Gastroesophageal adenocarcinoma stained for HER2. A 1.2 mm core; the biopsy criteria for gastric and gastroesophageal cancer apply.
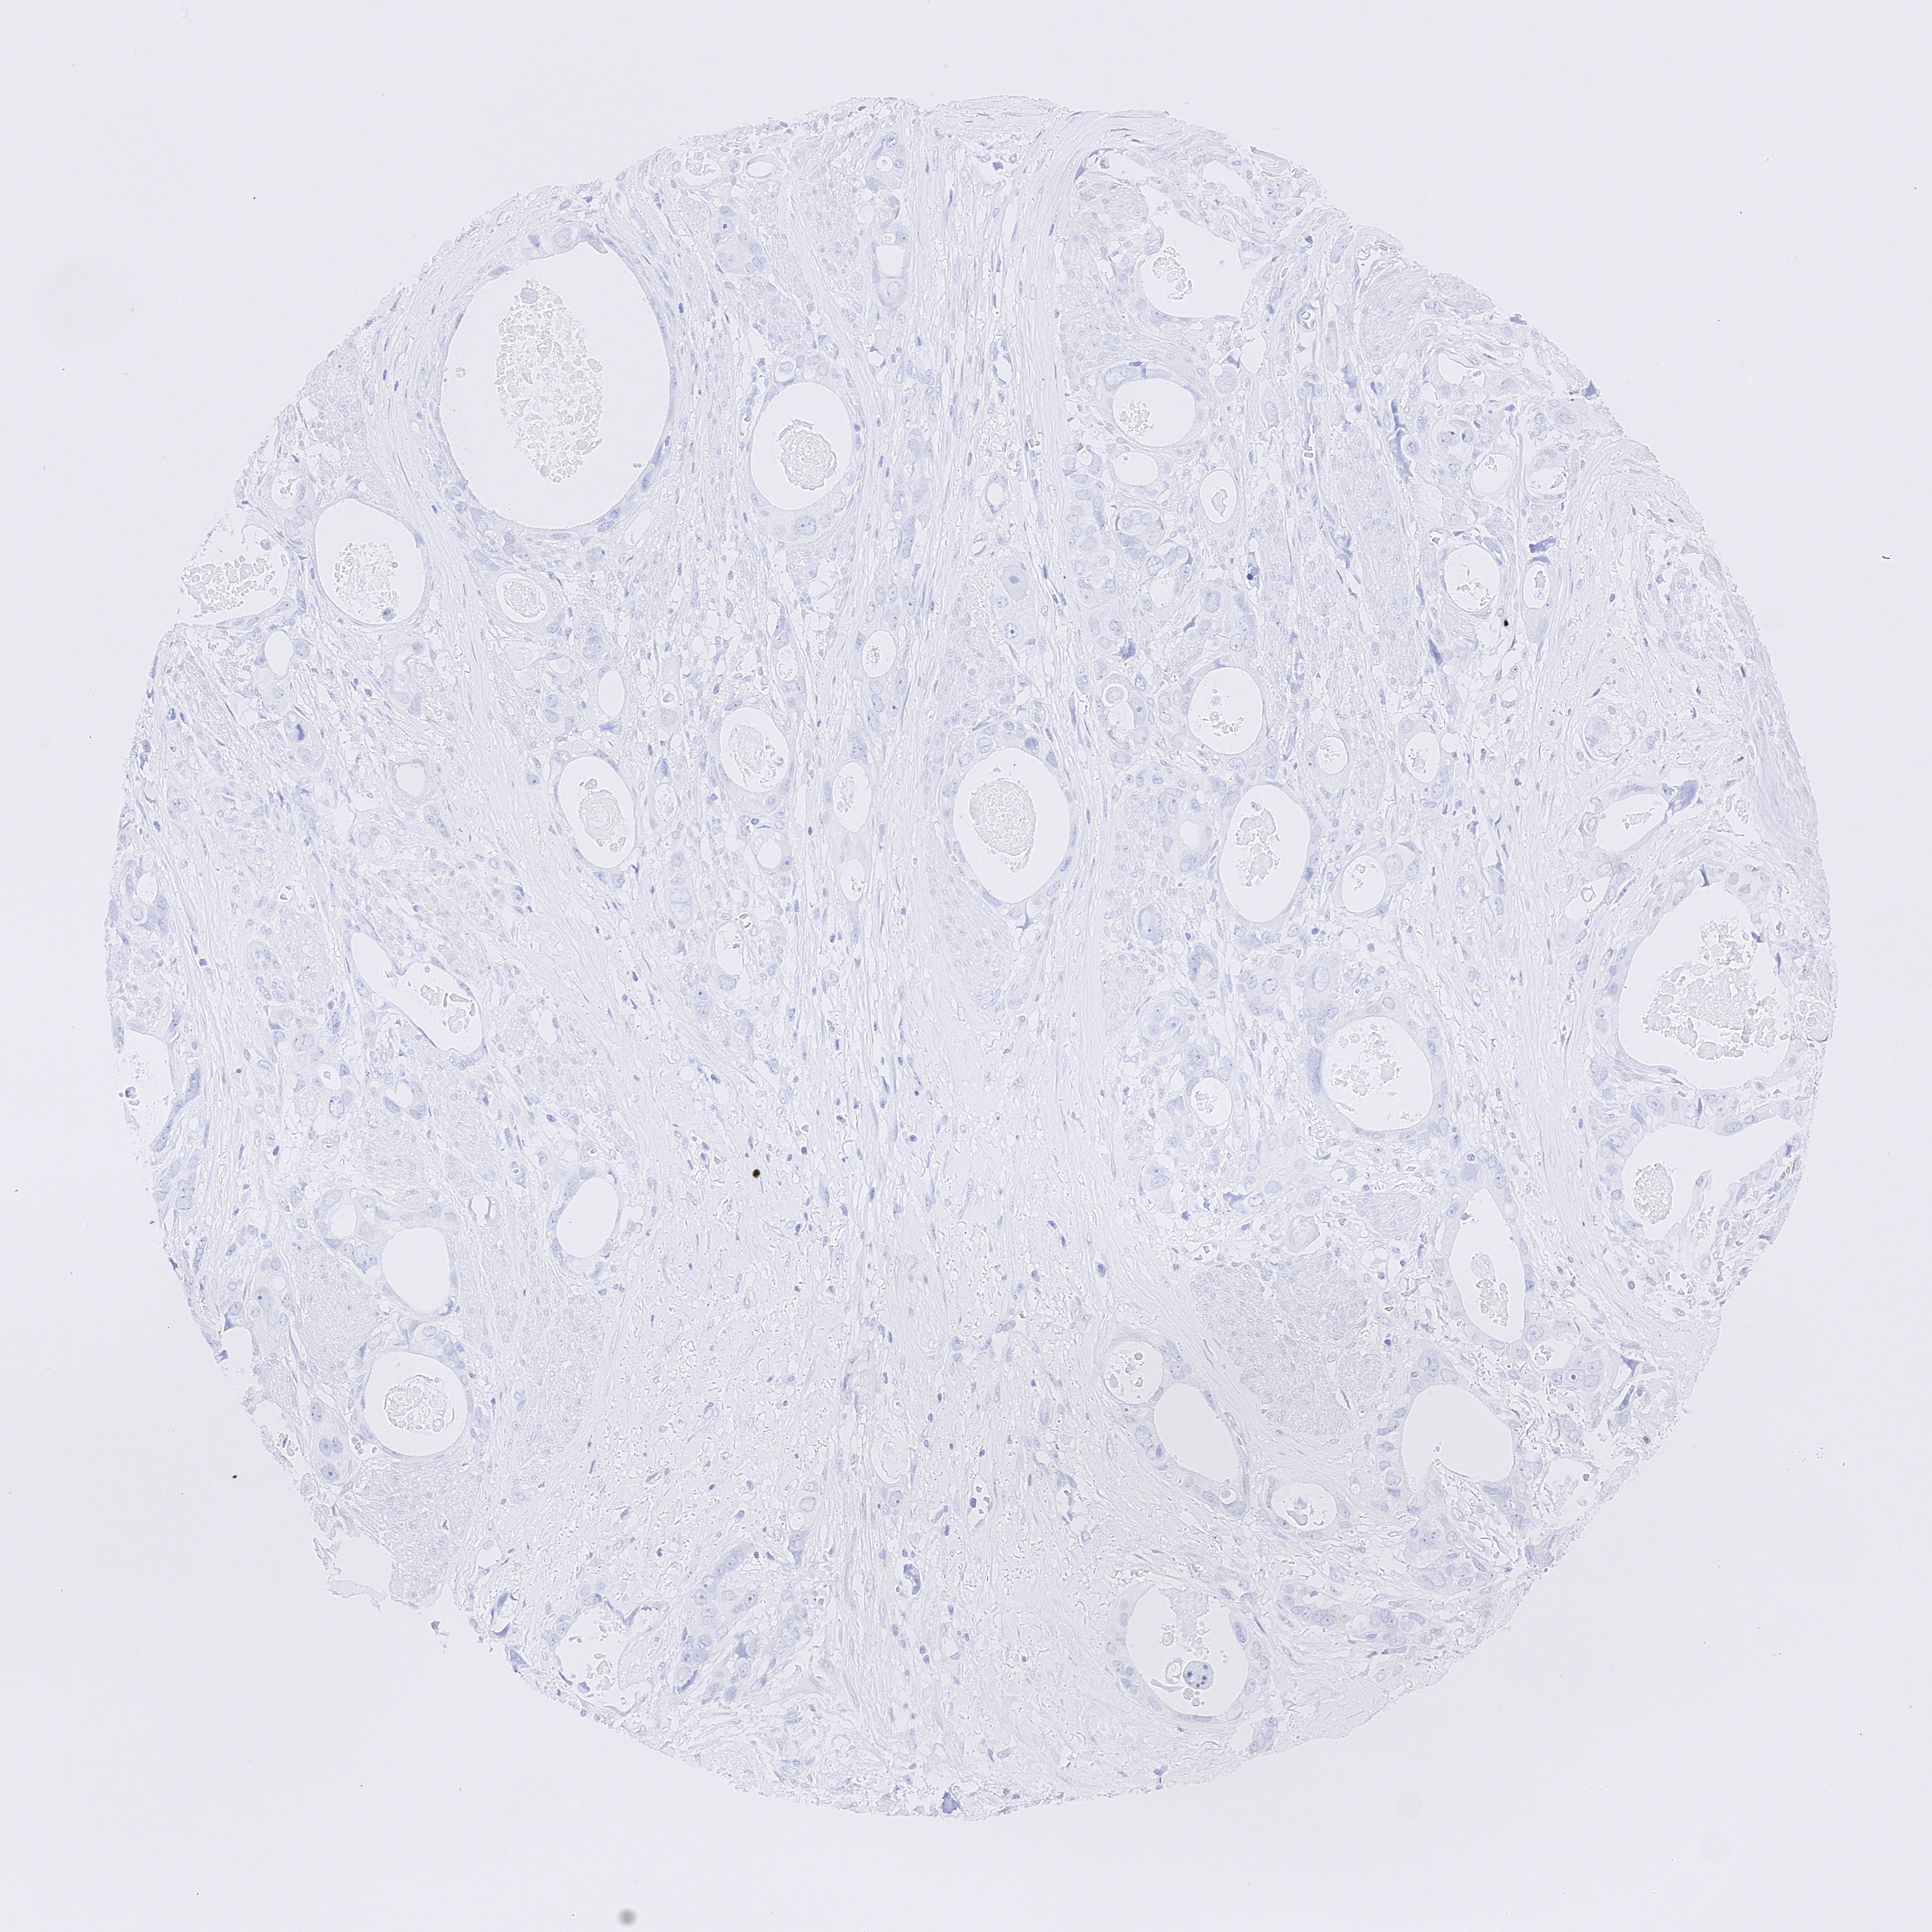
HER2 IHC score: 0 (negative).